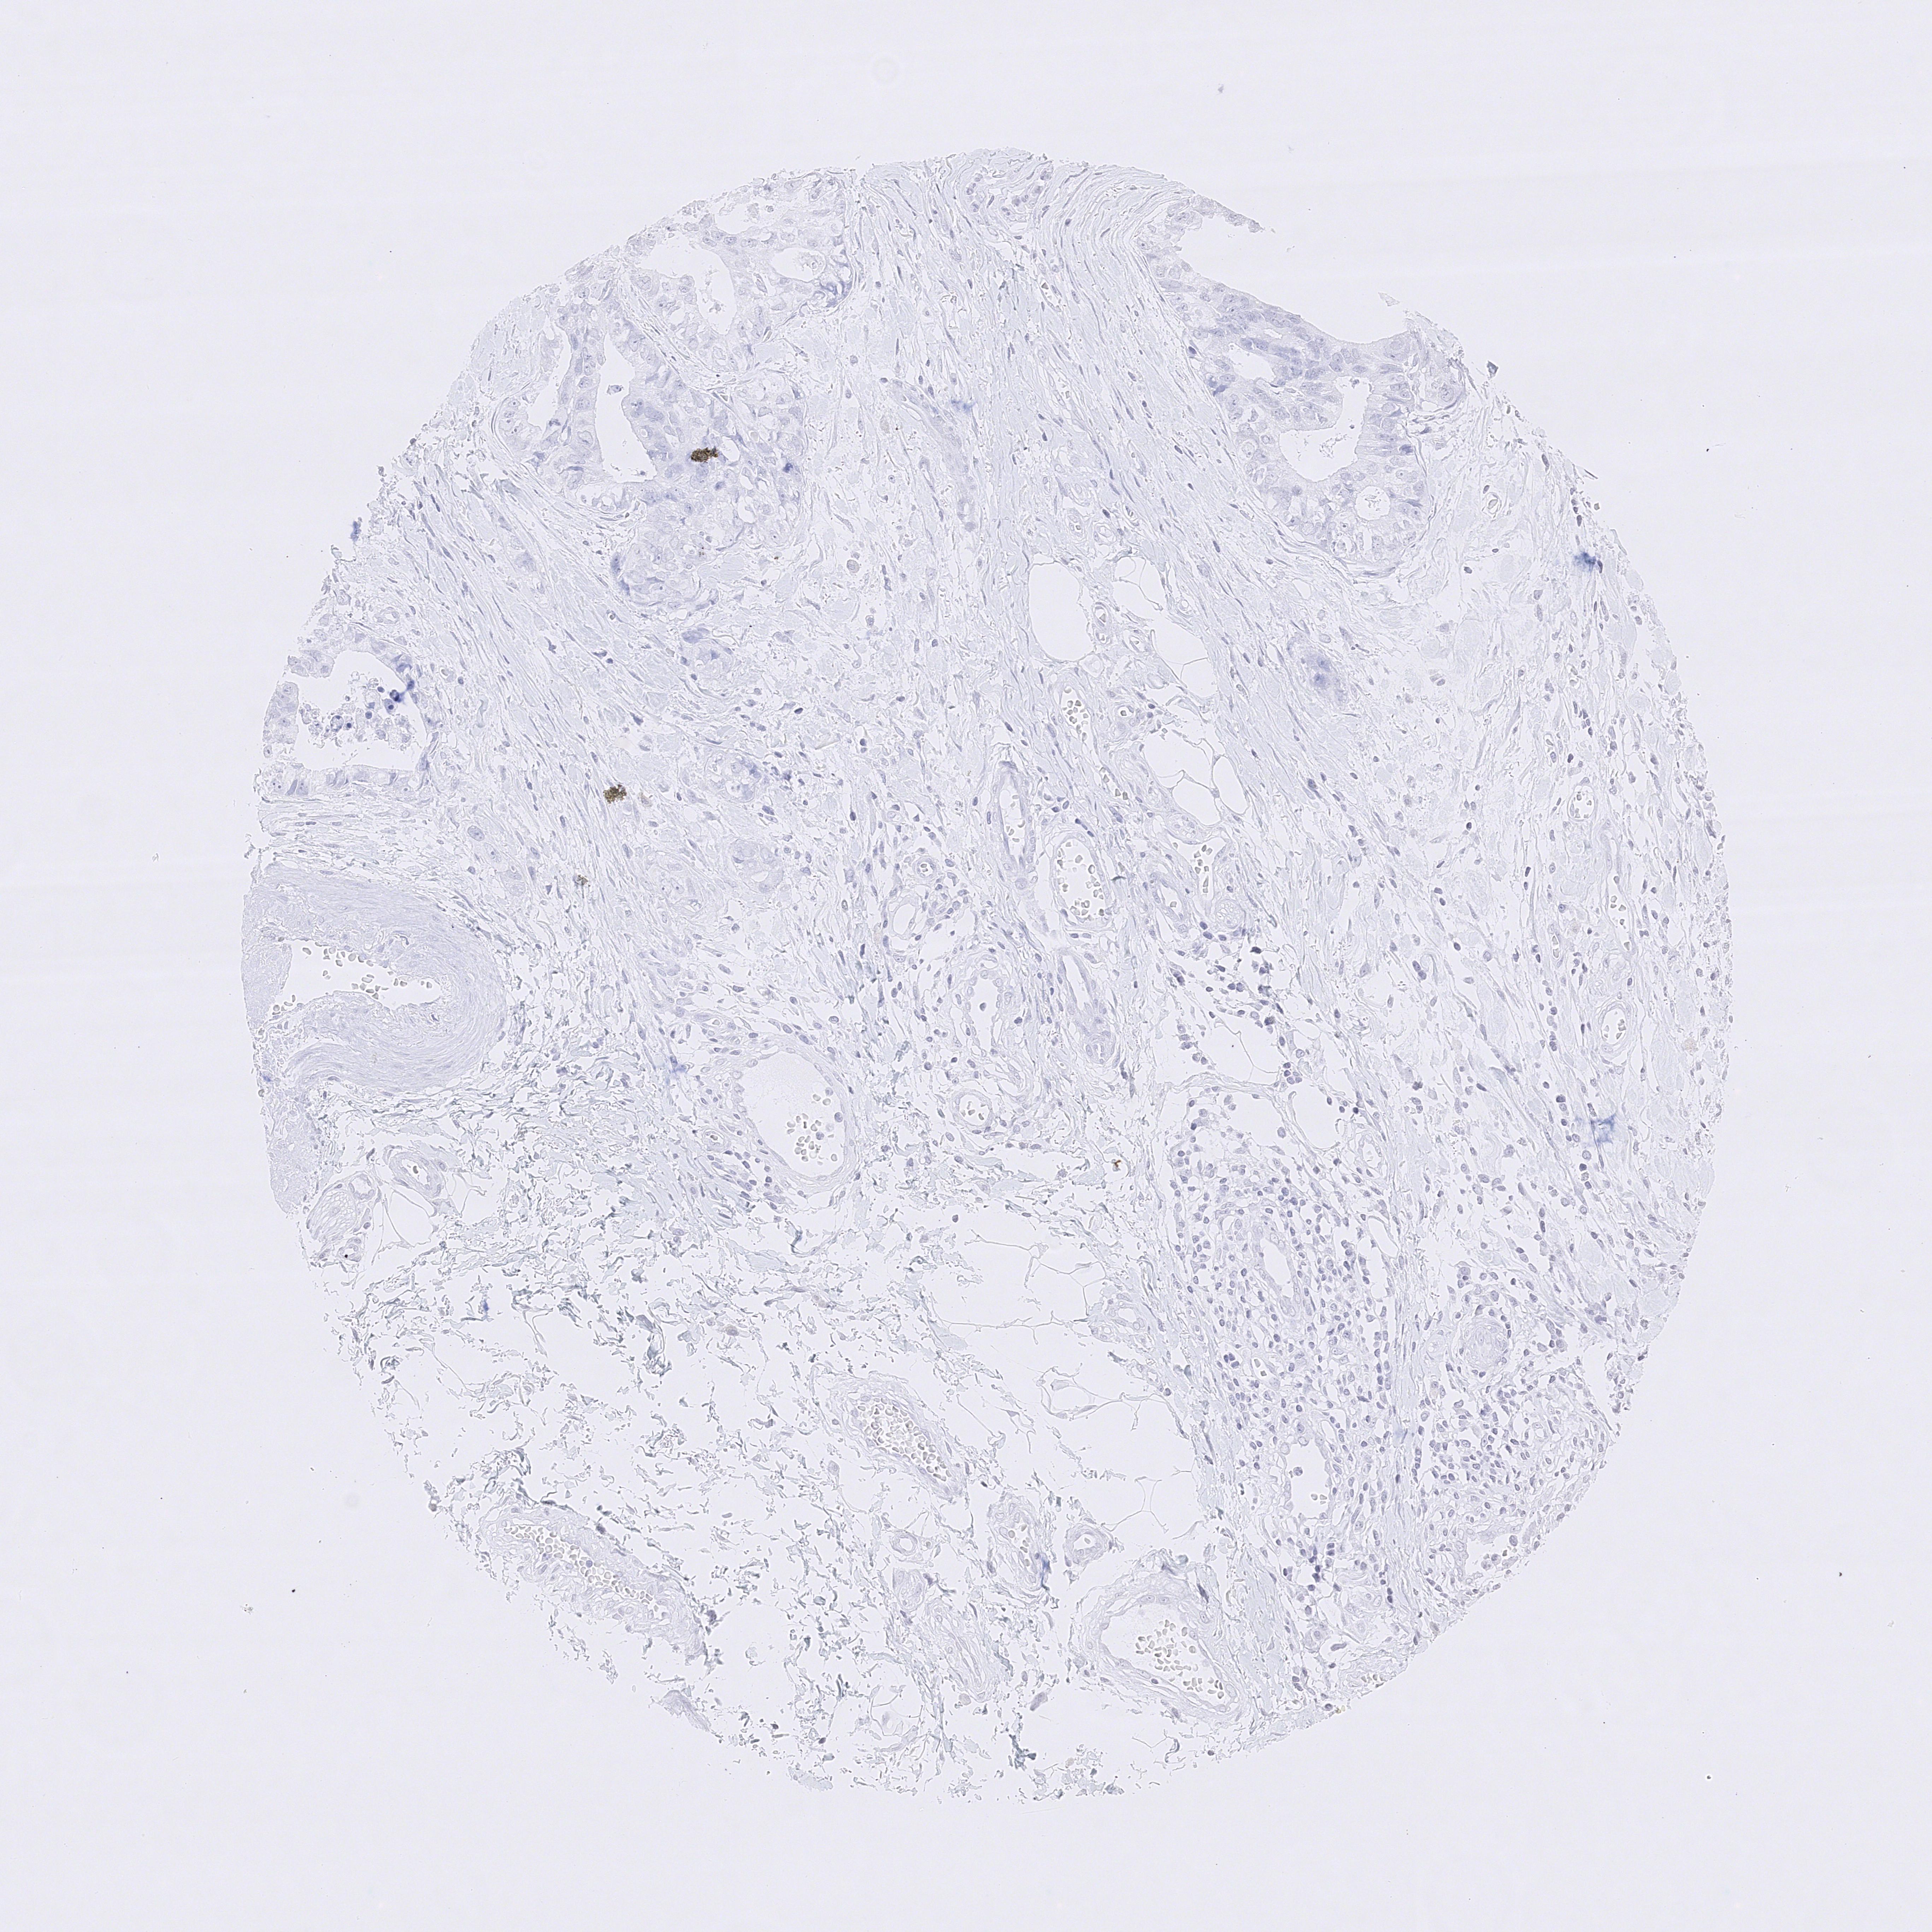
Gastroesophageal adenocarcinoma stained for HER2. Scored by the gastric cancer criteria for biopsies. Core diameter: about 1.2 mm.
HER2 score 0, negative.